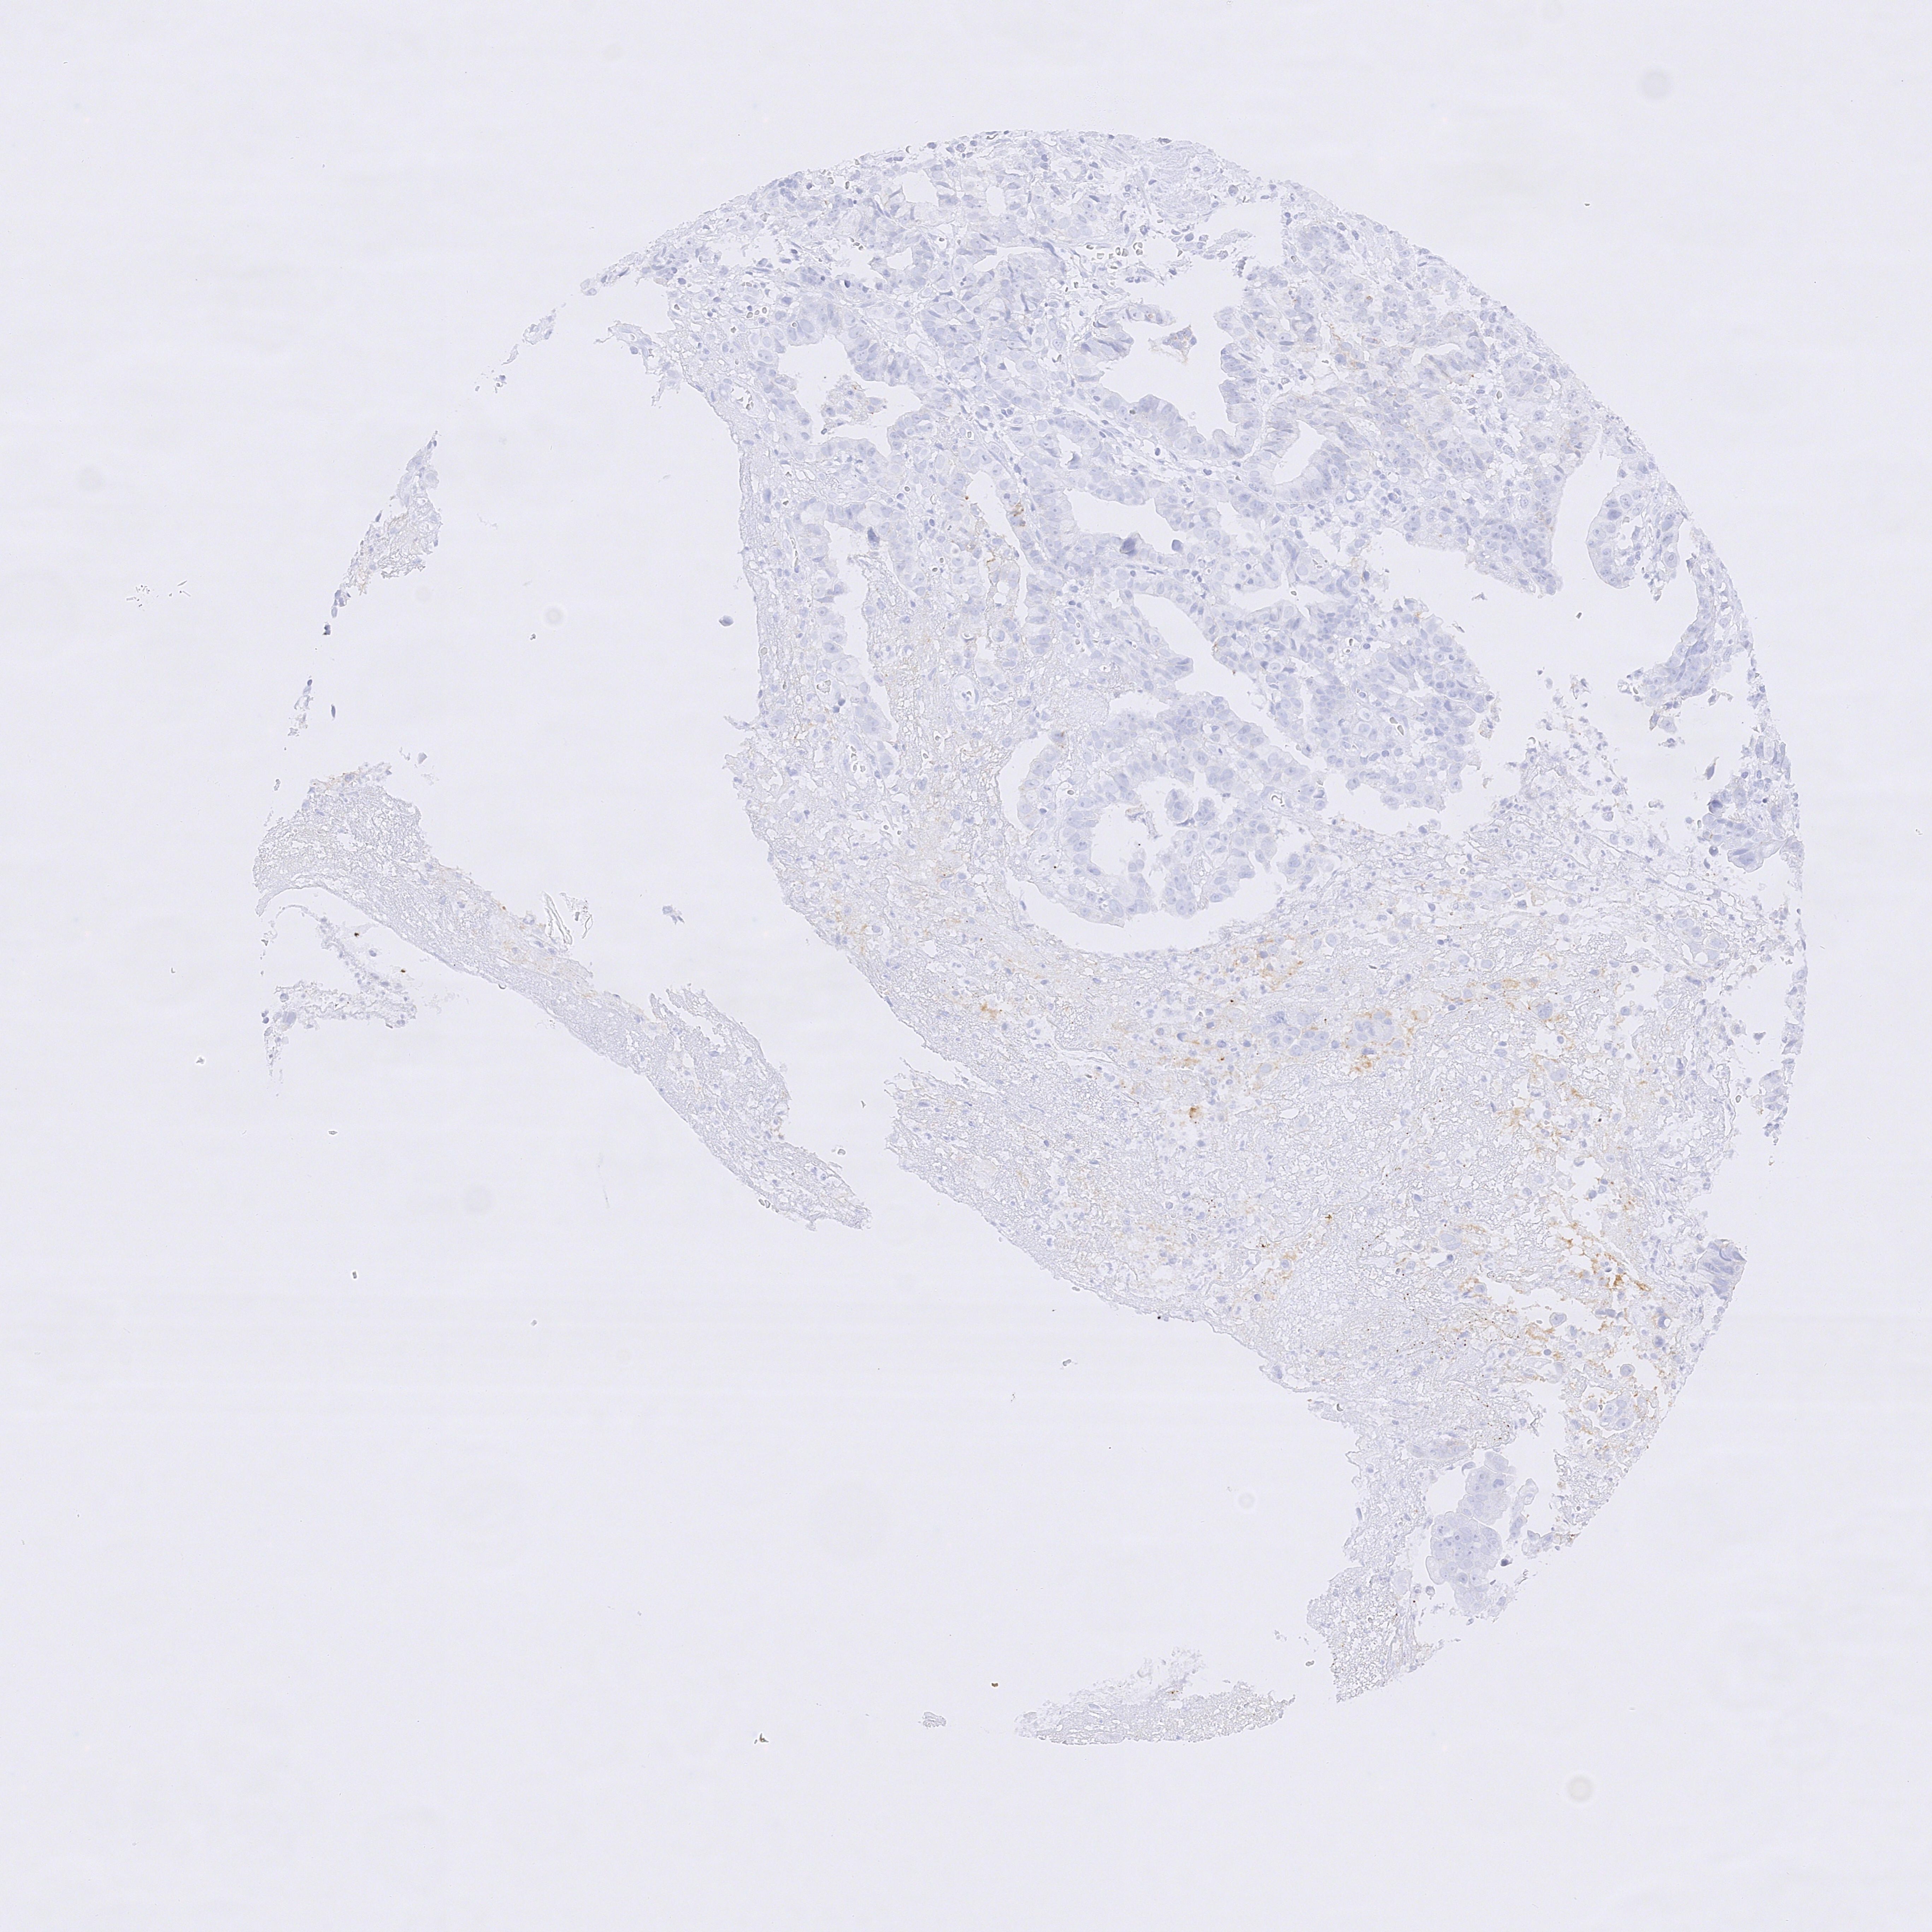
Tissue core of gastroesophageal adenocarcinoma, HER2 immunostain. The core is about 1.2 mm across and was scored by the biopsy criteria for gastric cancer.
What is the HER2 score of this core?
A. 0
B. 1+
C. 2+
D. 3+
A. 0